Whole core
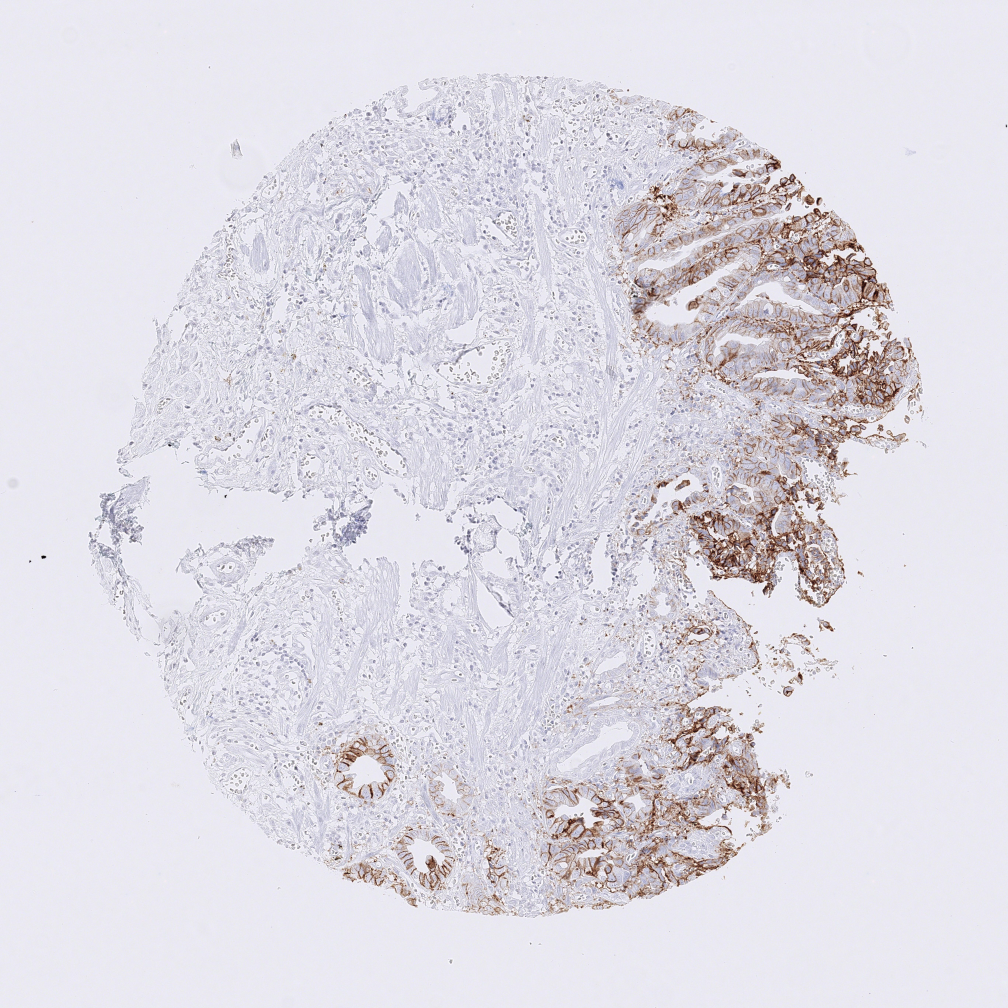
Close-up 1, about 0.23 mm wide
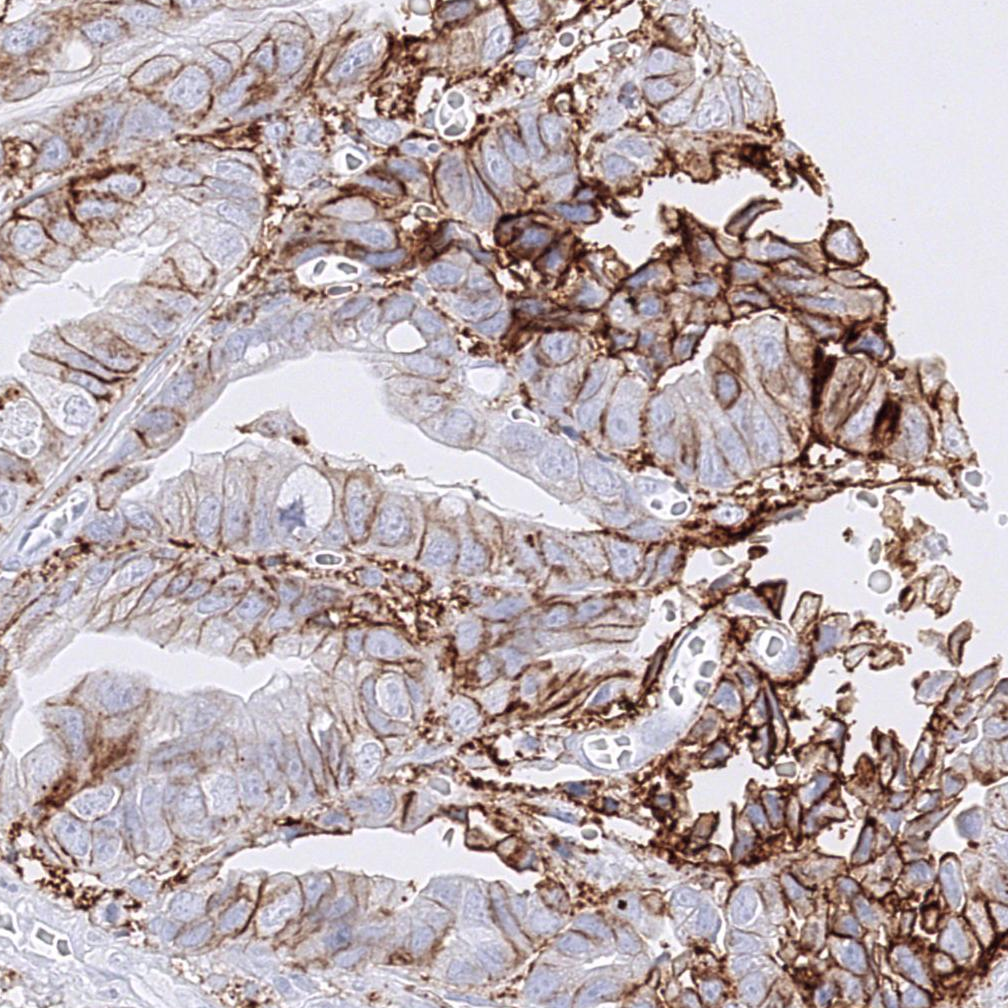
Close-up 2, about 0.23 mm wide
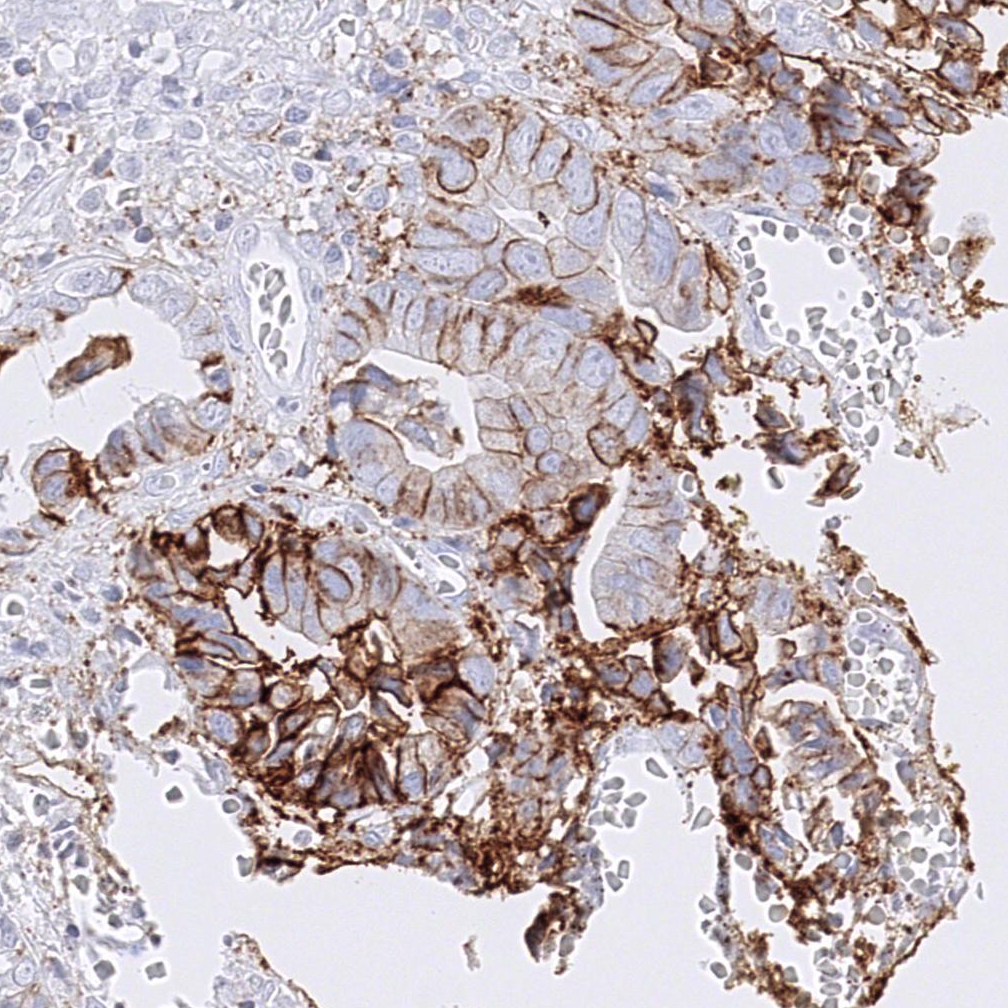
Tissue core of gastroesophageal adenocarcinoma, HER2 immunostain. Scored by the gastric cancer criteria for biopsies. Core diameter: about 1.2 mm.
{"her2_ihc_score": "3+", "interpretation": "positive"}